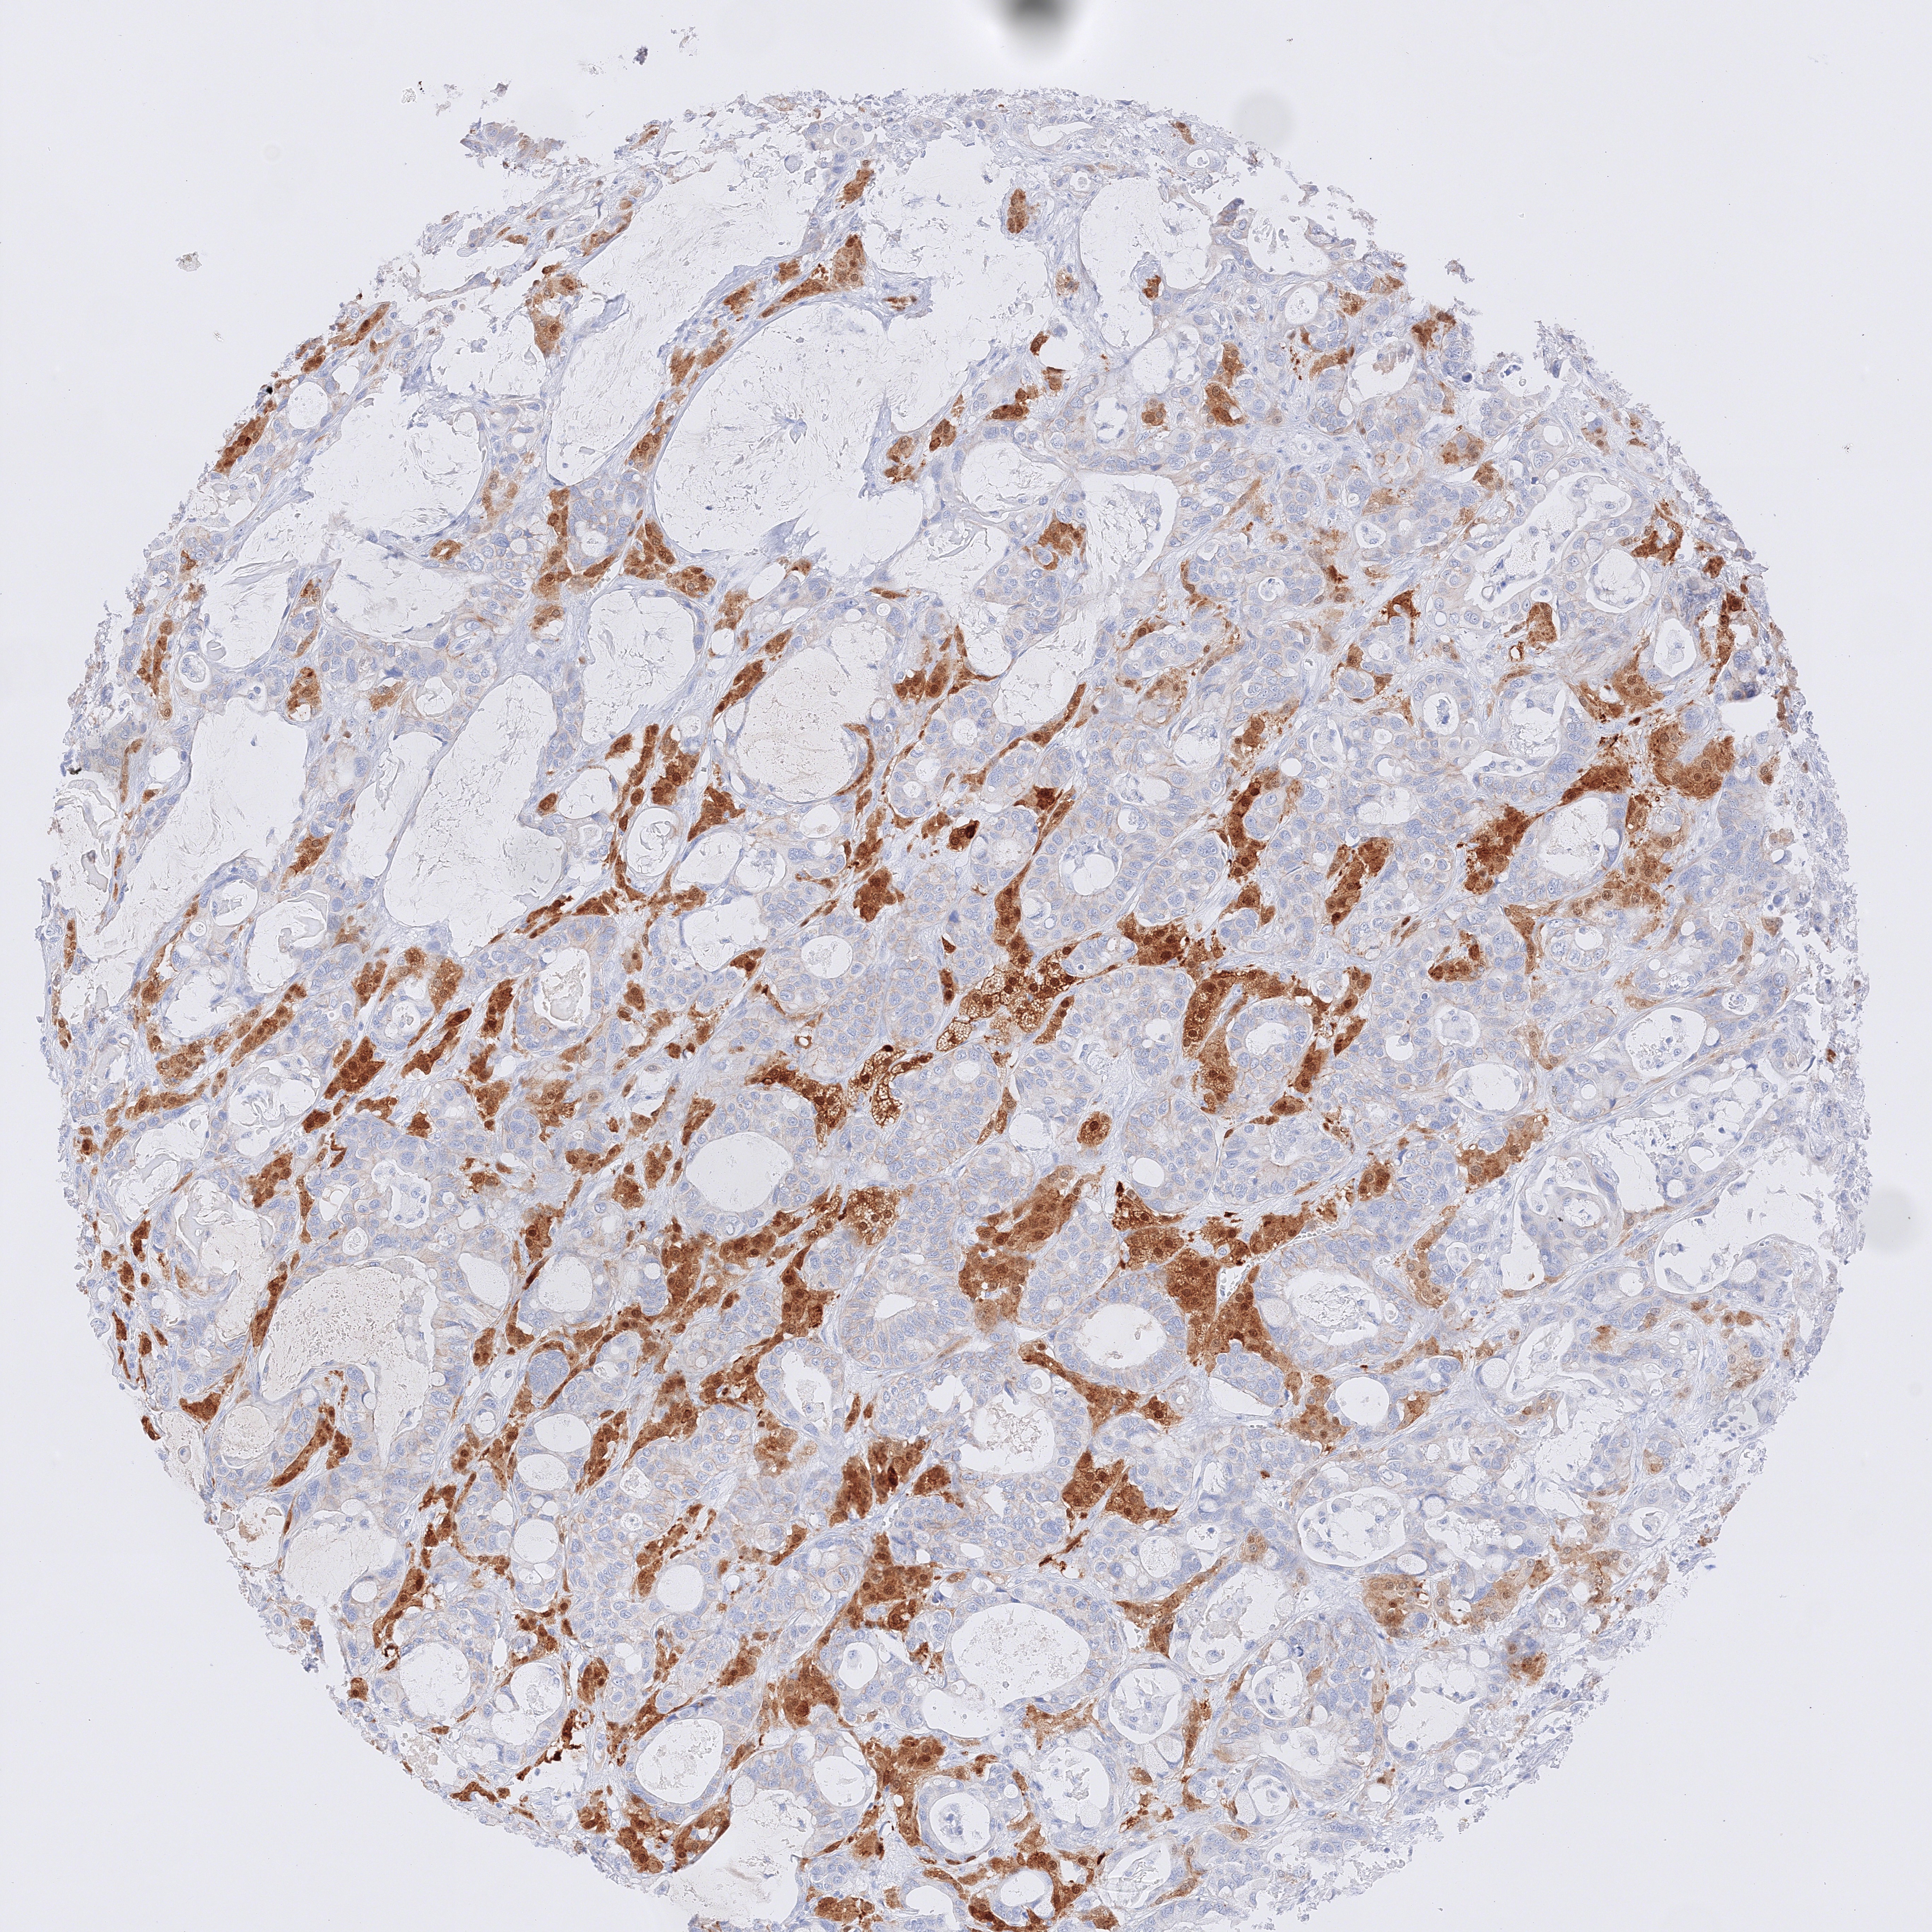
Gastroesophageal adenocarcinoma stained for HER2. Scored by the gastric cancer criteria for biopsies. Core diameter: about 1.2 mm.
HER2 status: negative